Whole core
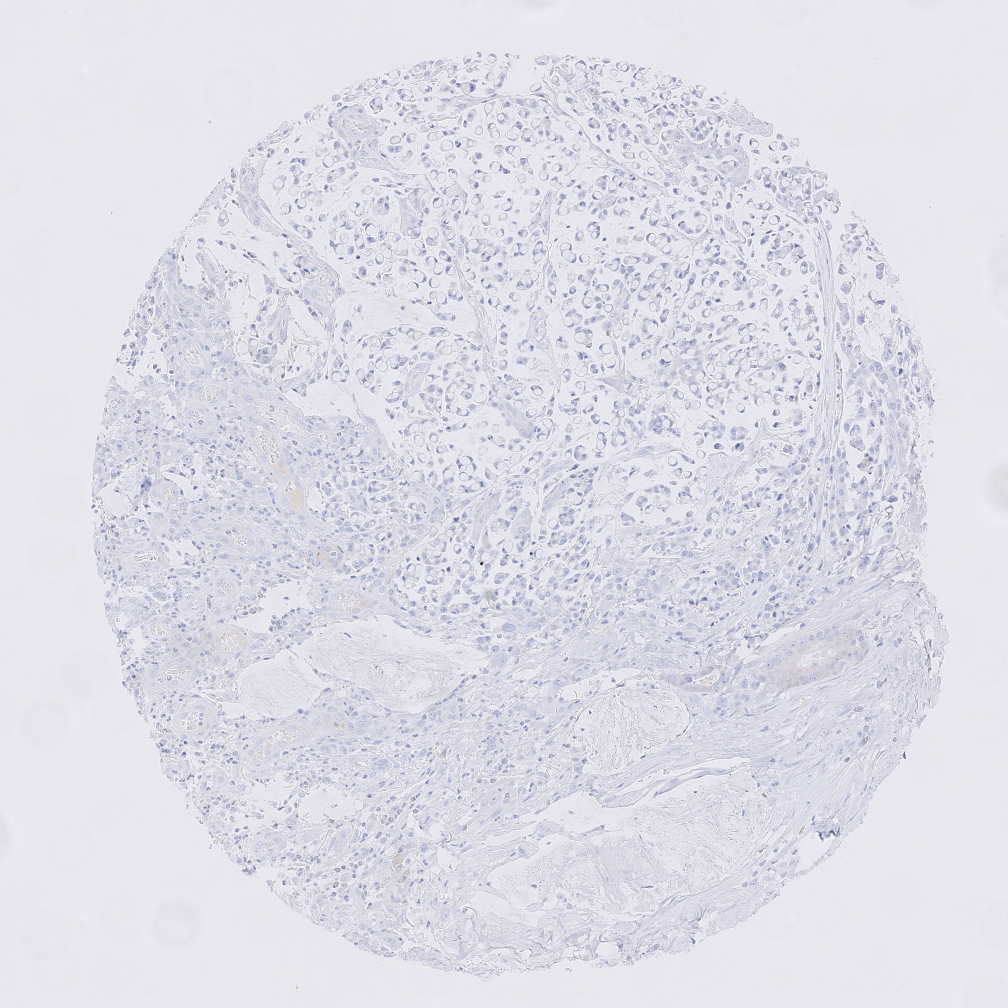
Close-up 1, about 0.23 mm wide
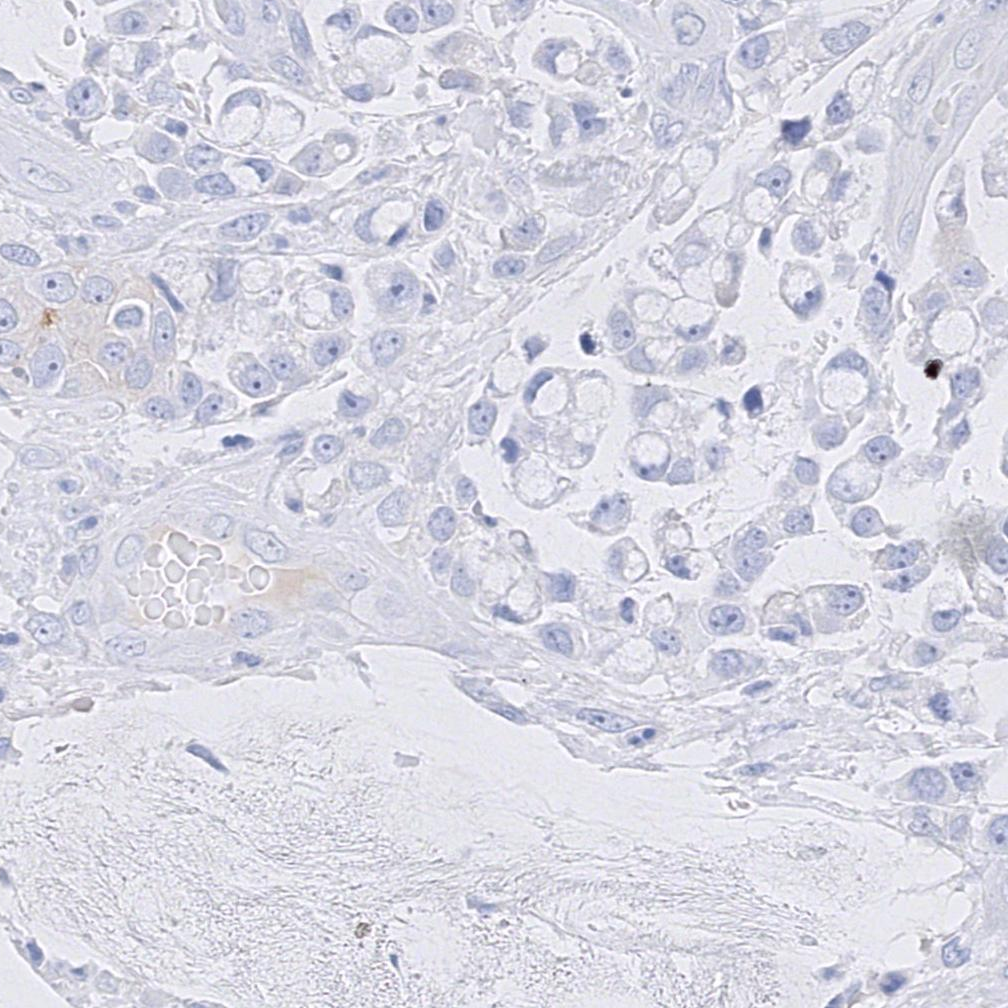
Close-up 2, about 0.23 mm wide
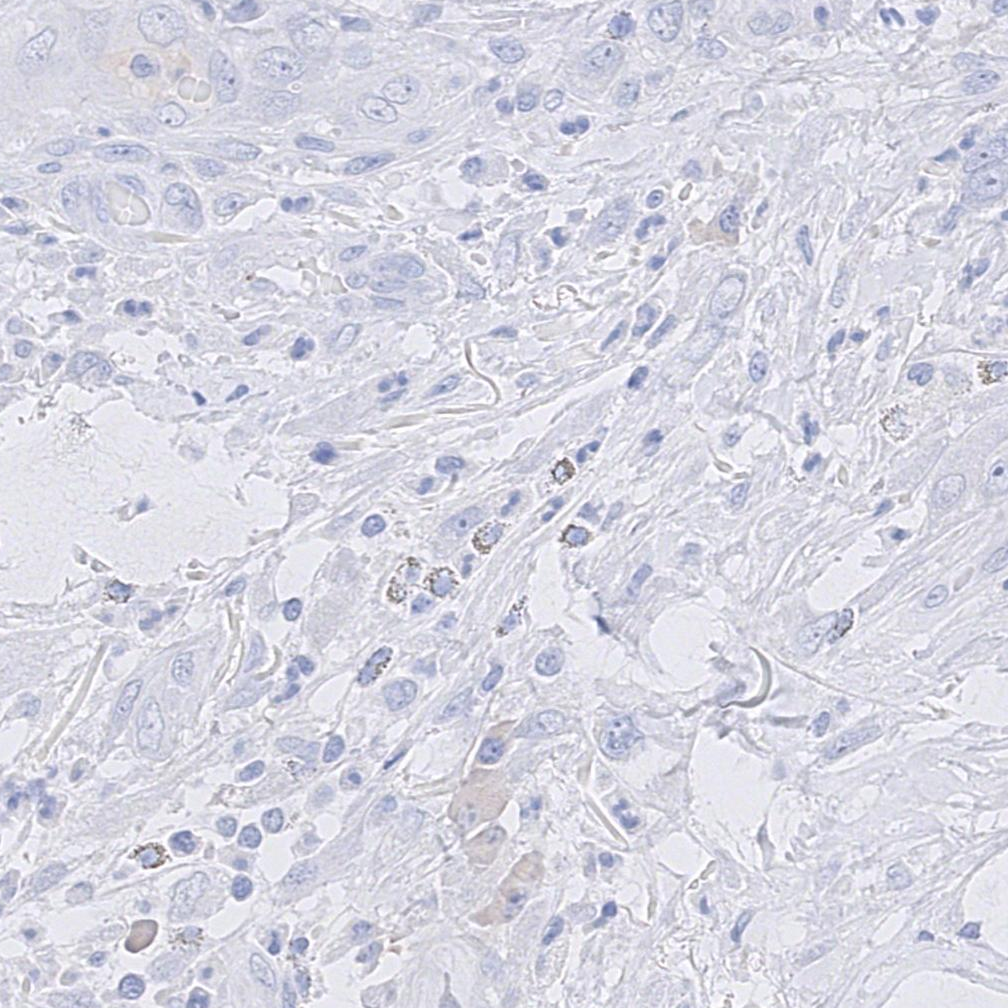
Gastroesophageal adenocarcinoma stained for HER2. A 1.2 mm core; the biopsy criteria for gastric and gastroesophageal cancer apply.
HER2 status: negative